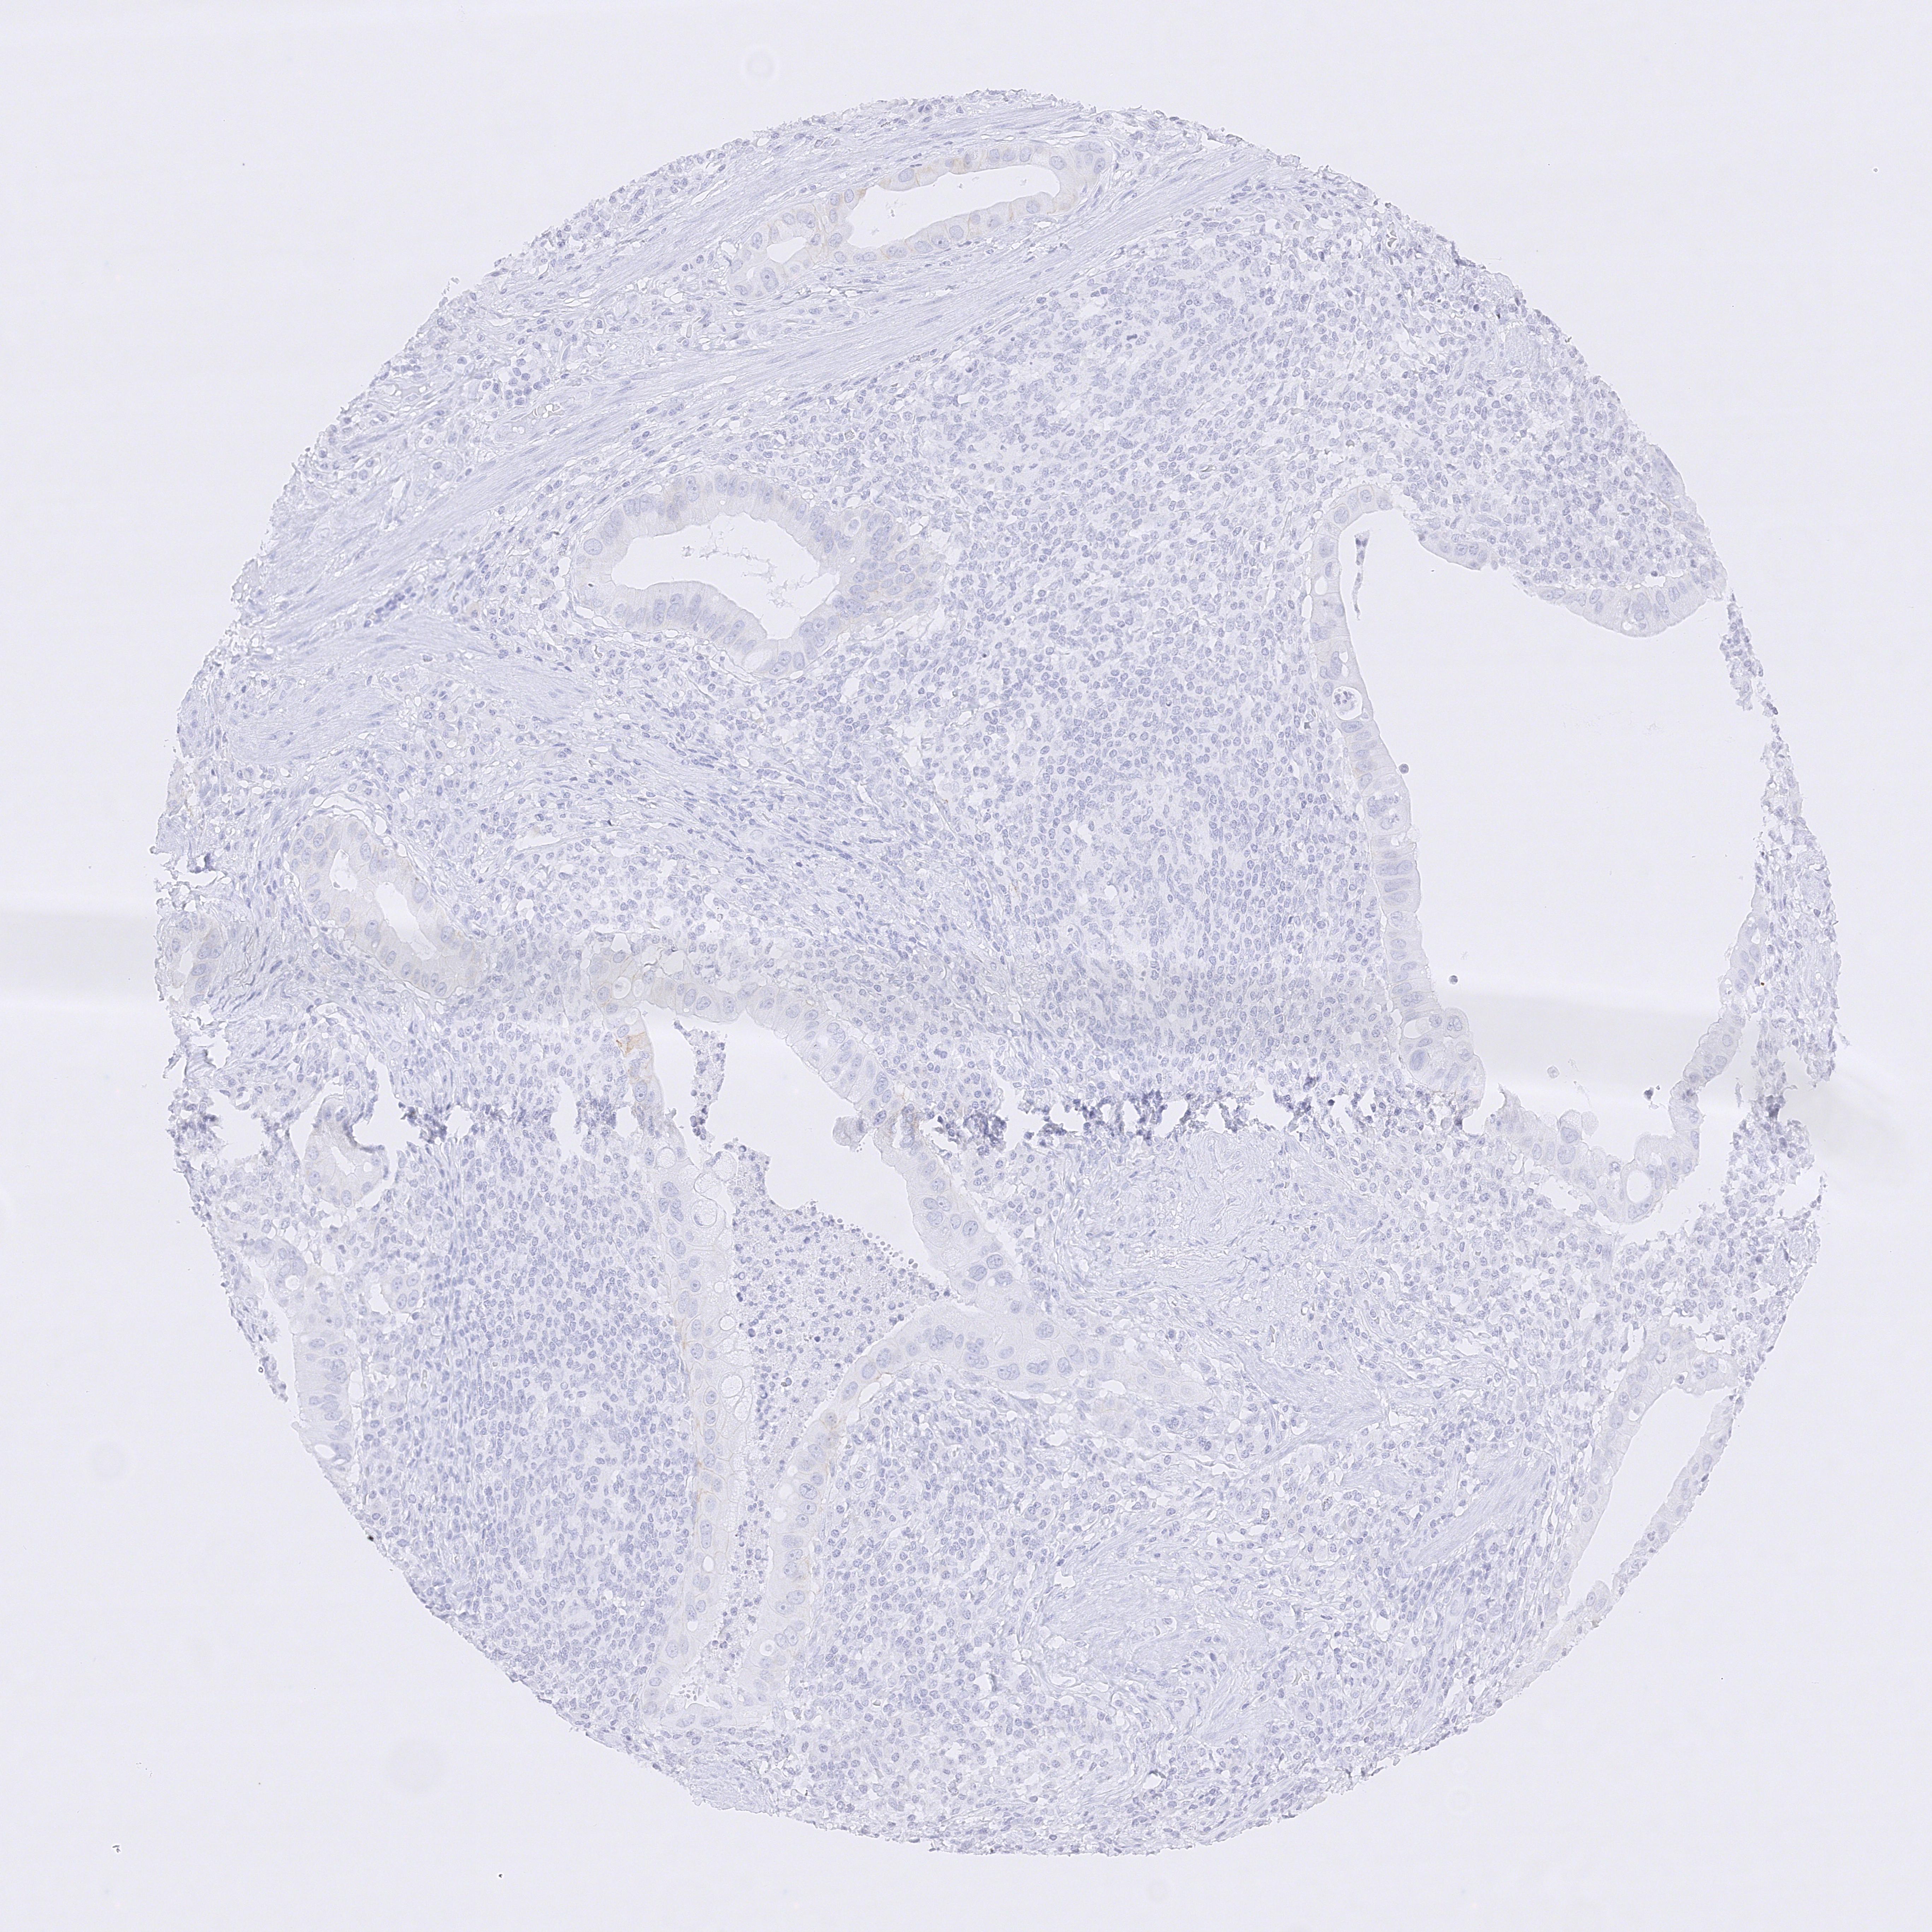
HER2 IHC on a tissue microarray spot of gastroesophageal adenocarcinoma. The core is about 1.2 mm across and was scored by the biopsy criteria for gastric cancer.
HER2 score: 0
Interpretation: negative